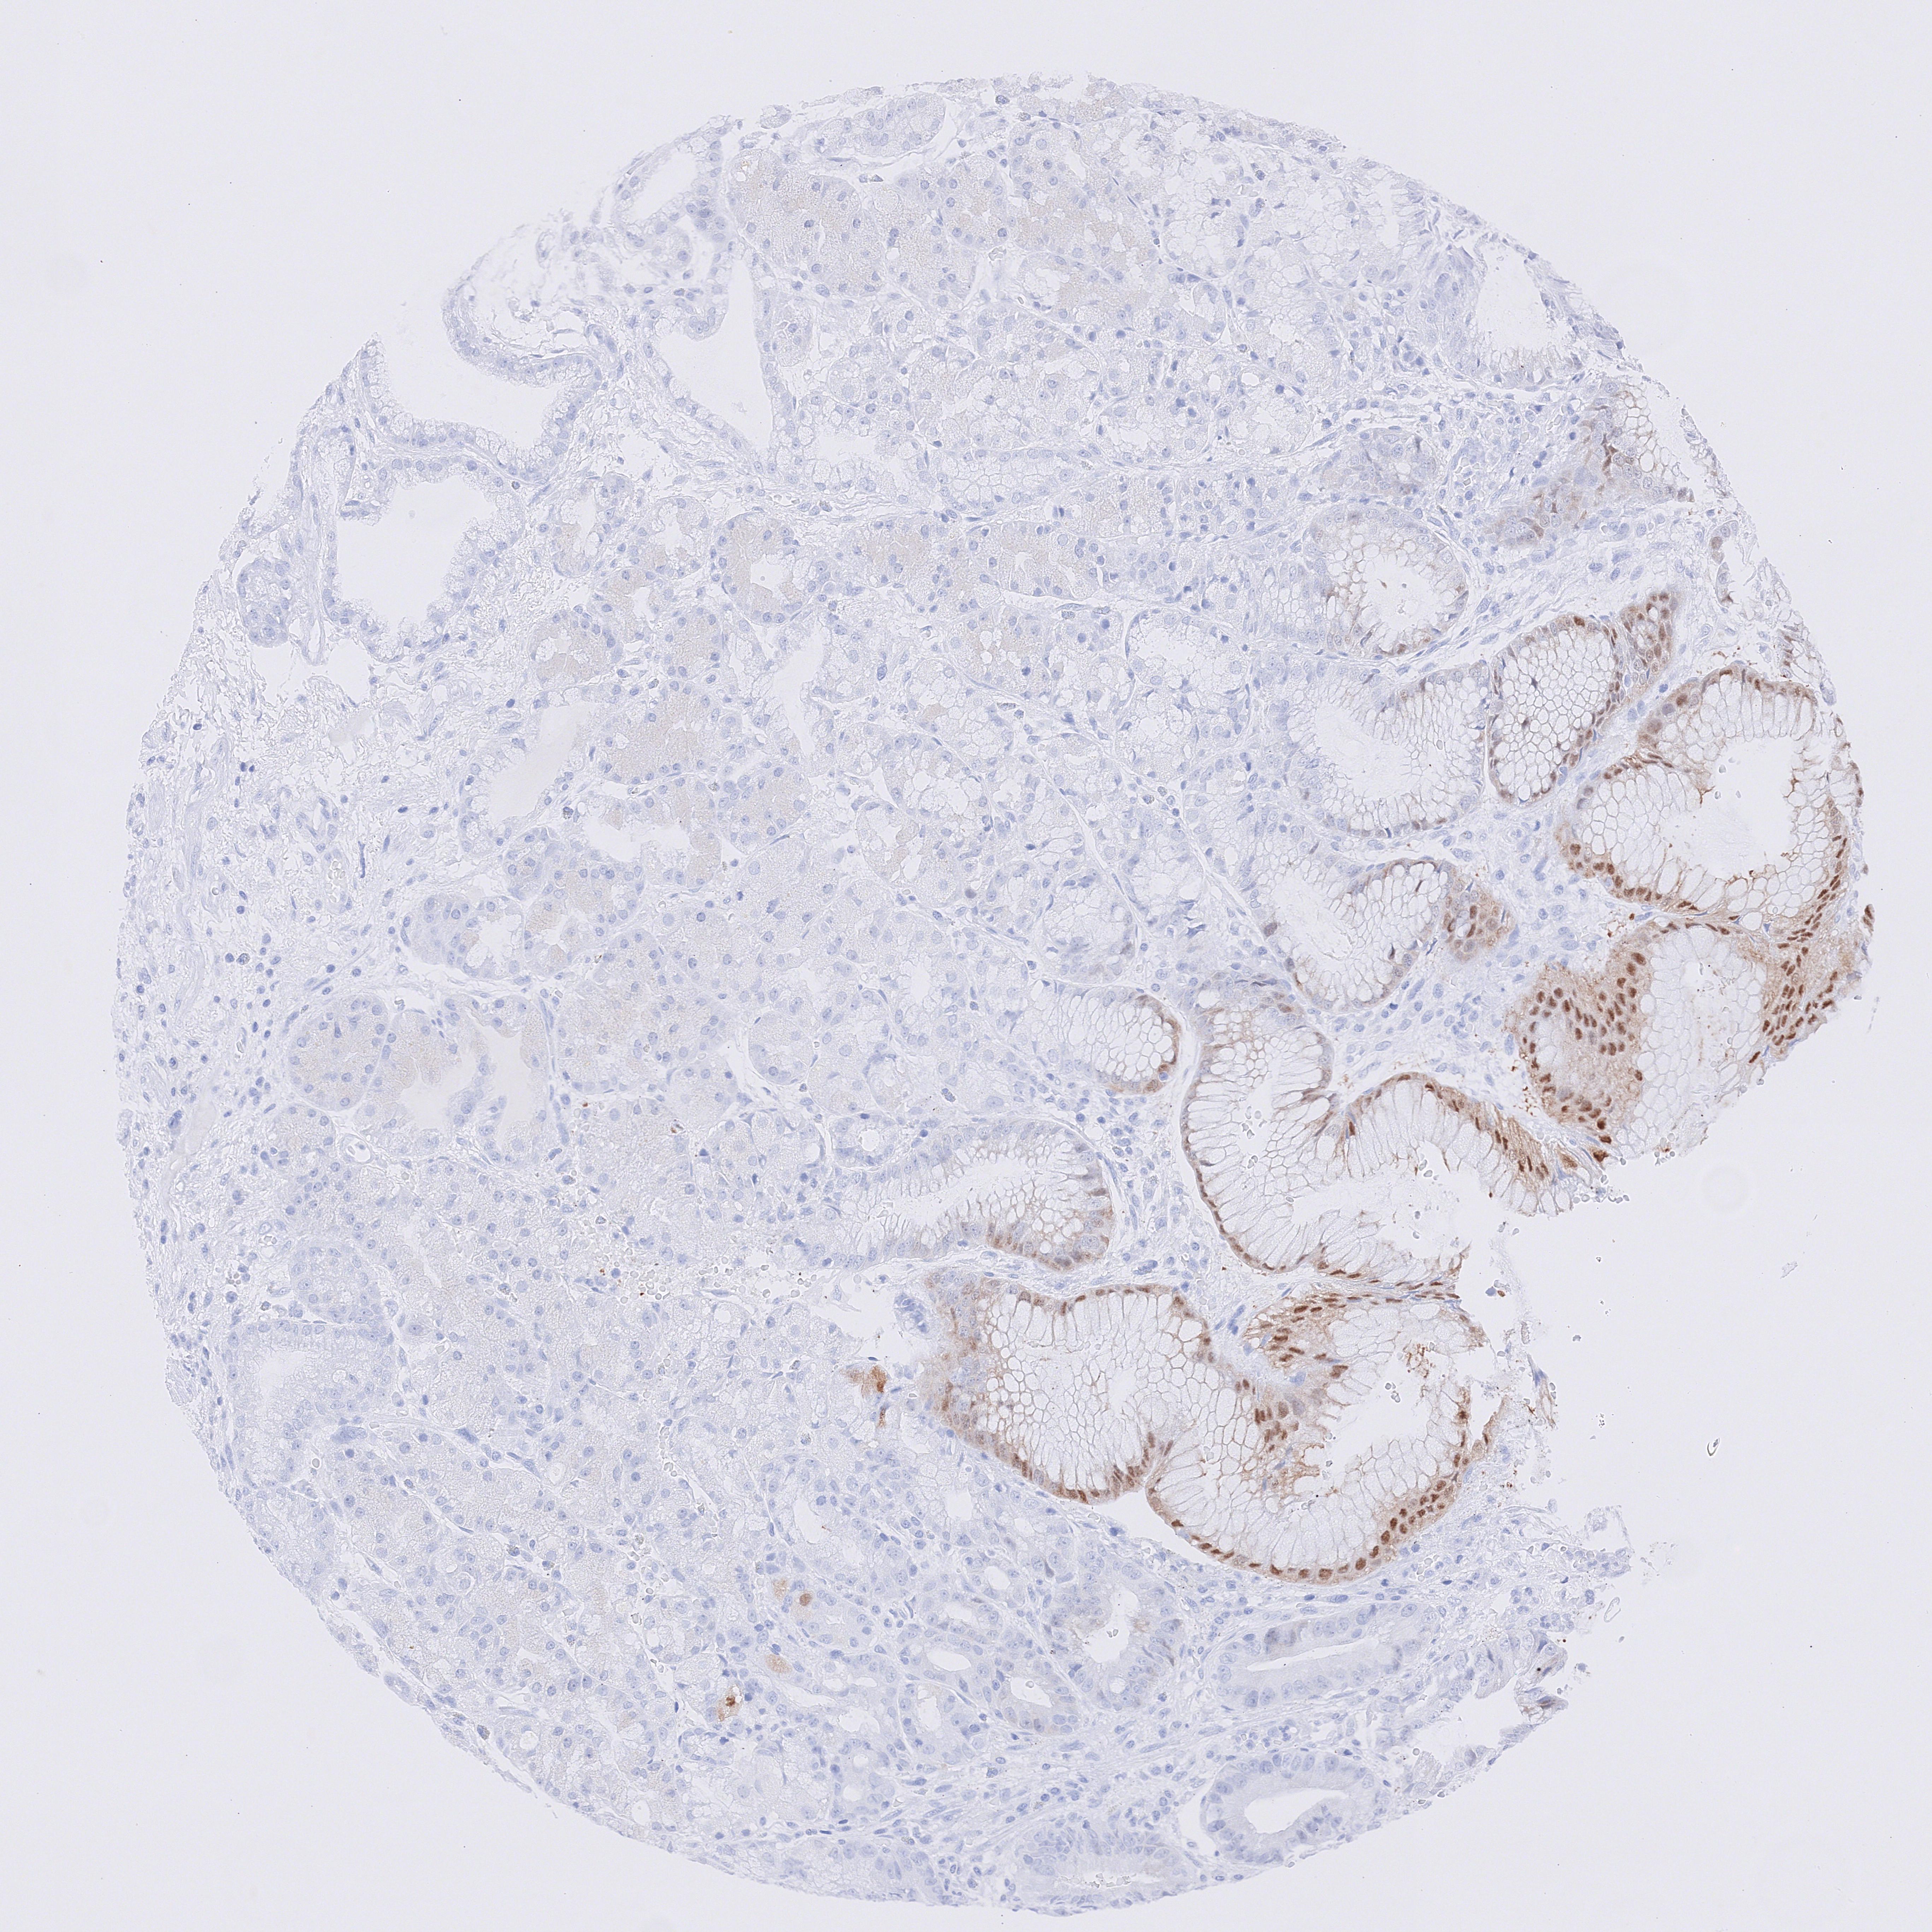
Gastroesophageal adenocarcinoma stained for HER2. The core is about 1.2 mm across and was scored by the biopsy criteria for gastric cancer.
HER2 score: 0
Interpretation: negative